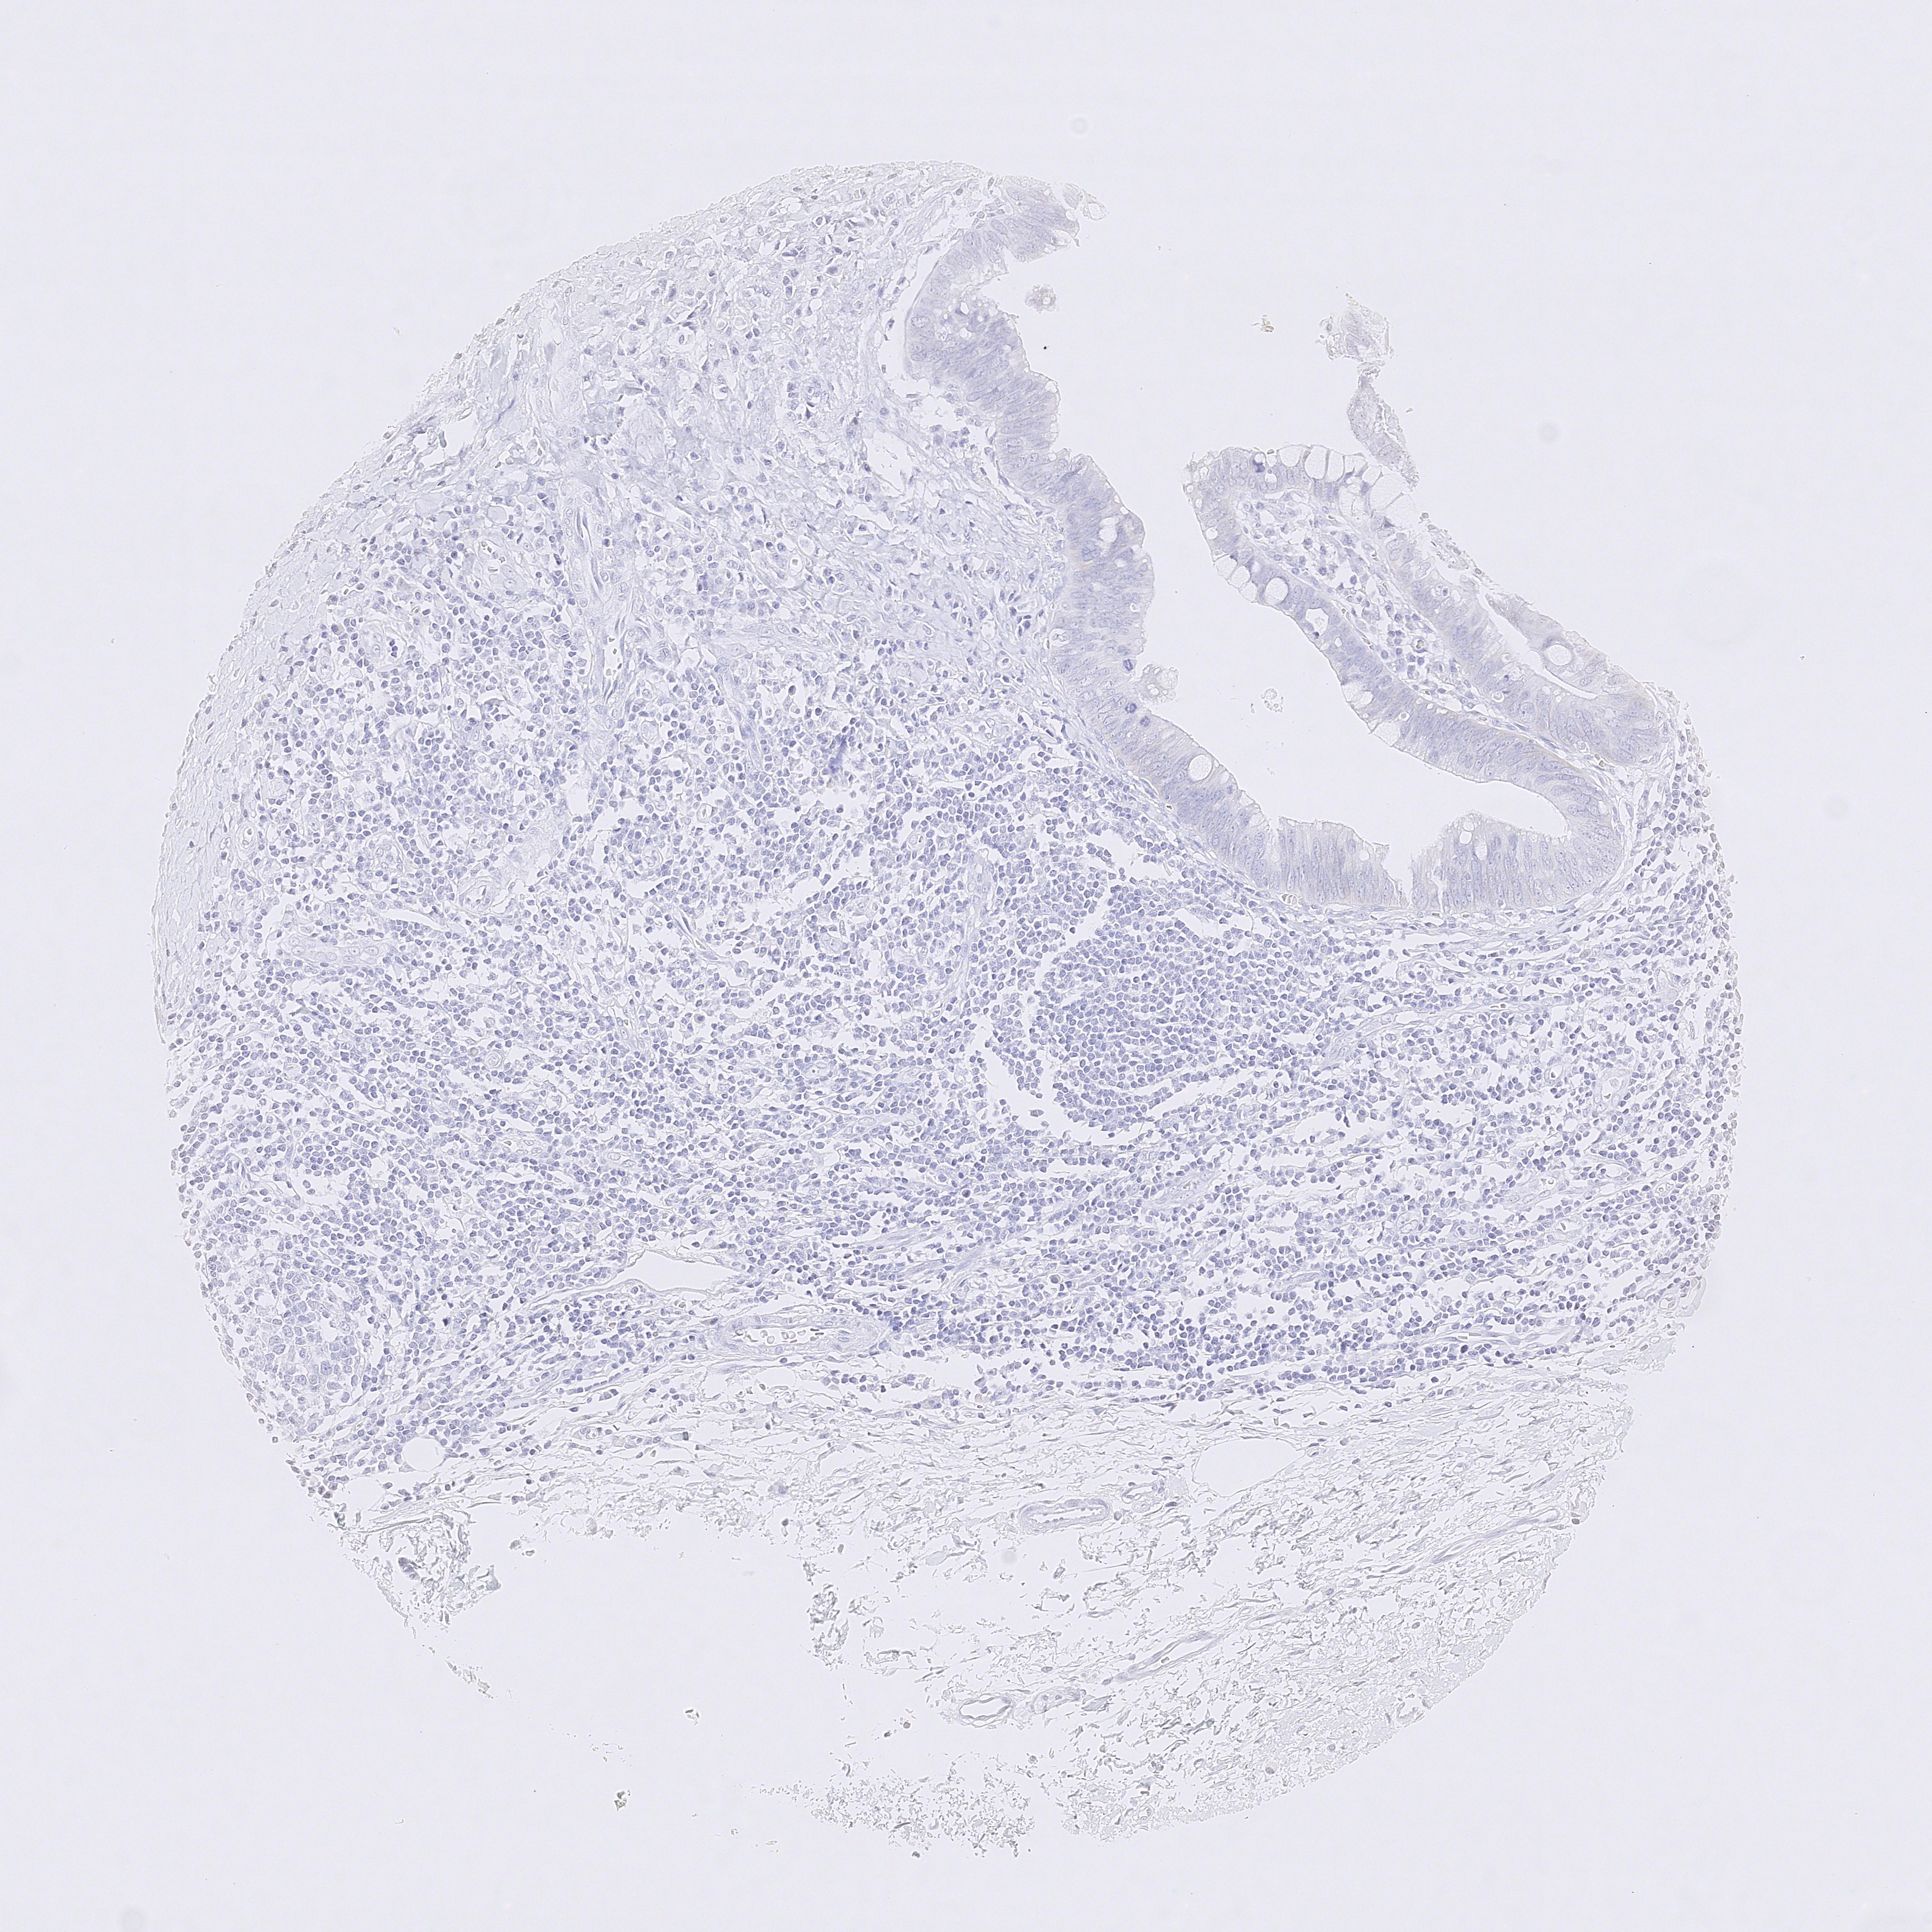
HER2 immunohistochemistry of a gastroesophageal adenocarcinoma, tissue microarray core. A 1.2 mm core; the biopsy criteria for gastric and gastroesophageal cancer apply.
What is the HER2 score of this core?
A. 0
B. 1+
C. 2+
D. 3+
A. 0